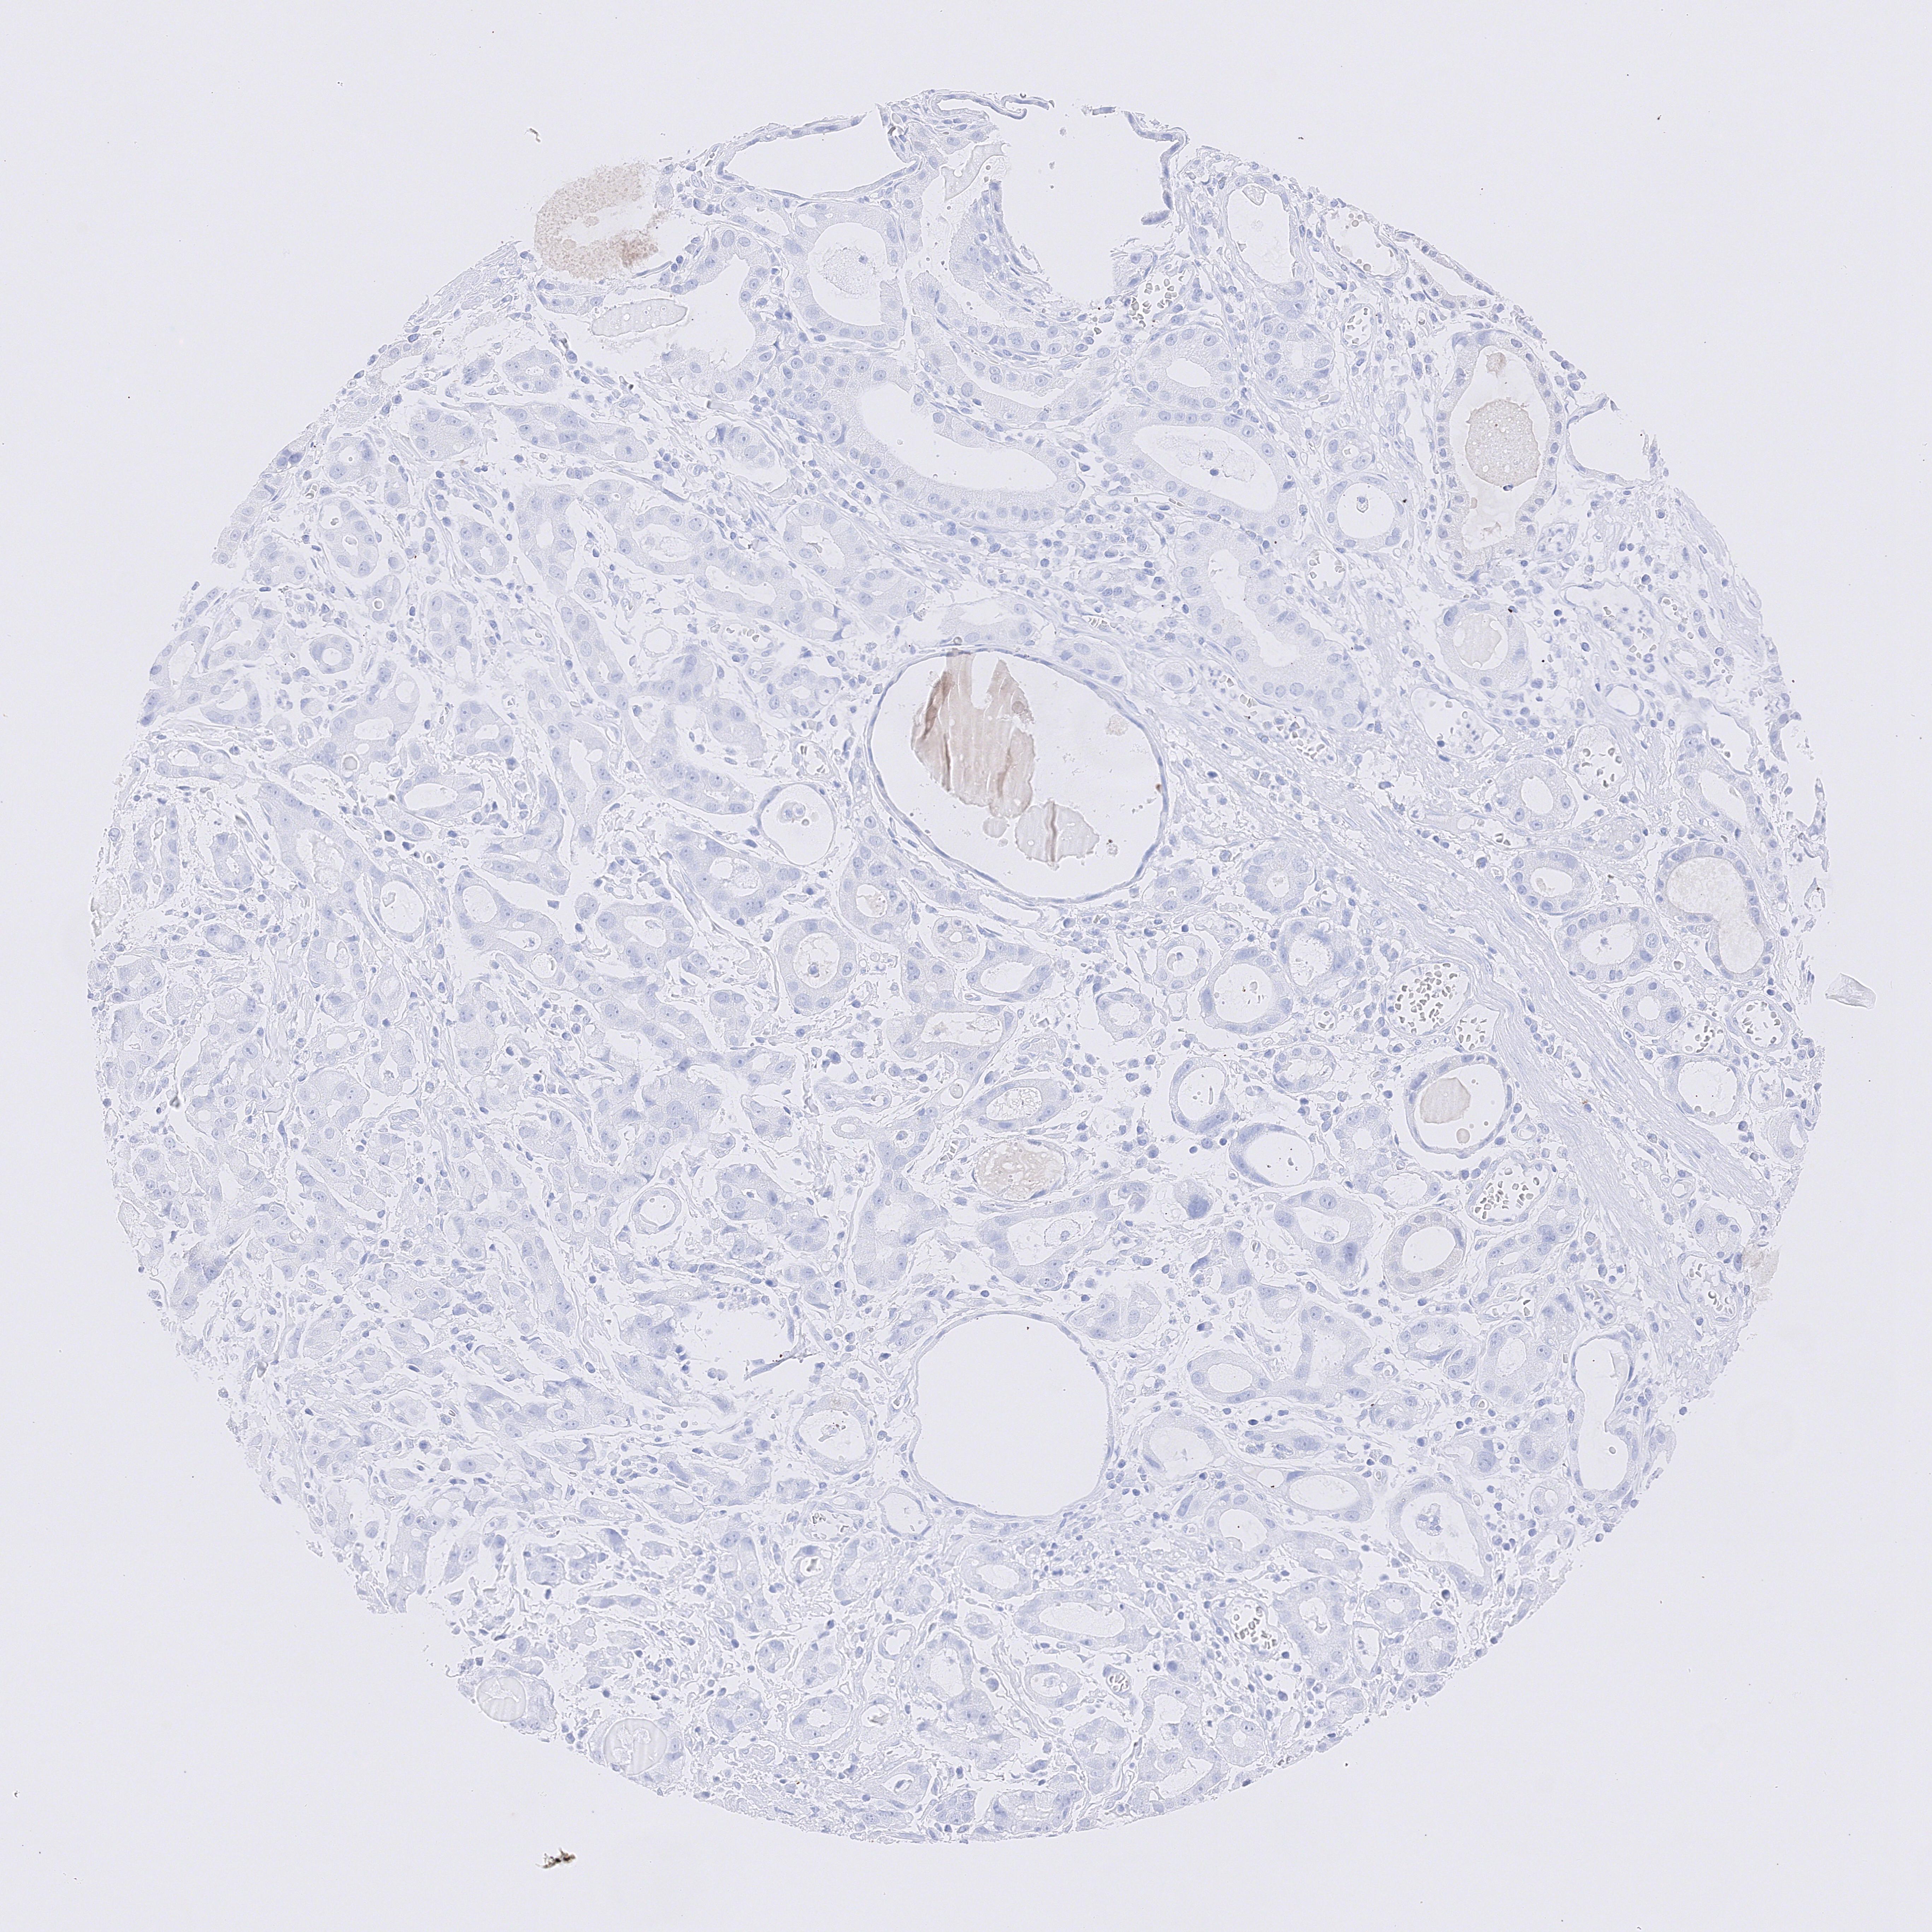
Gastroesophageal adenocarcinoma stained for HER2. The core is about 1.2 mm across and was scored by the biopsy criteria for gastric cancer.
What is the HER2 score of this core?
HER2 IHC score: 0 (negative).